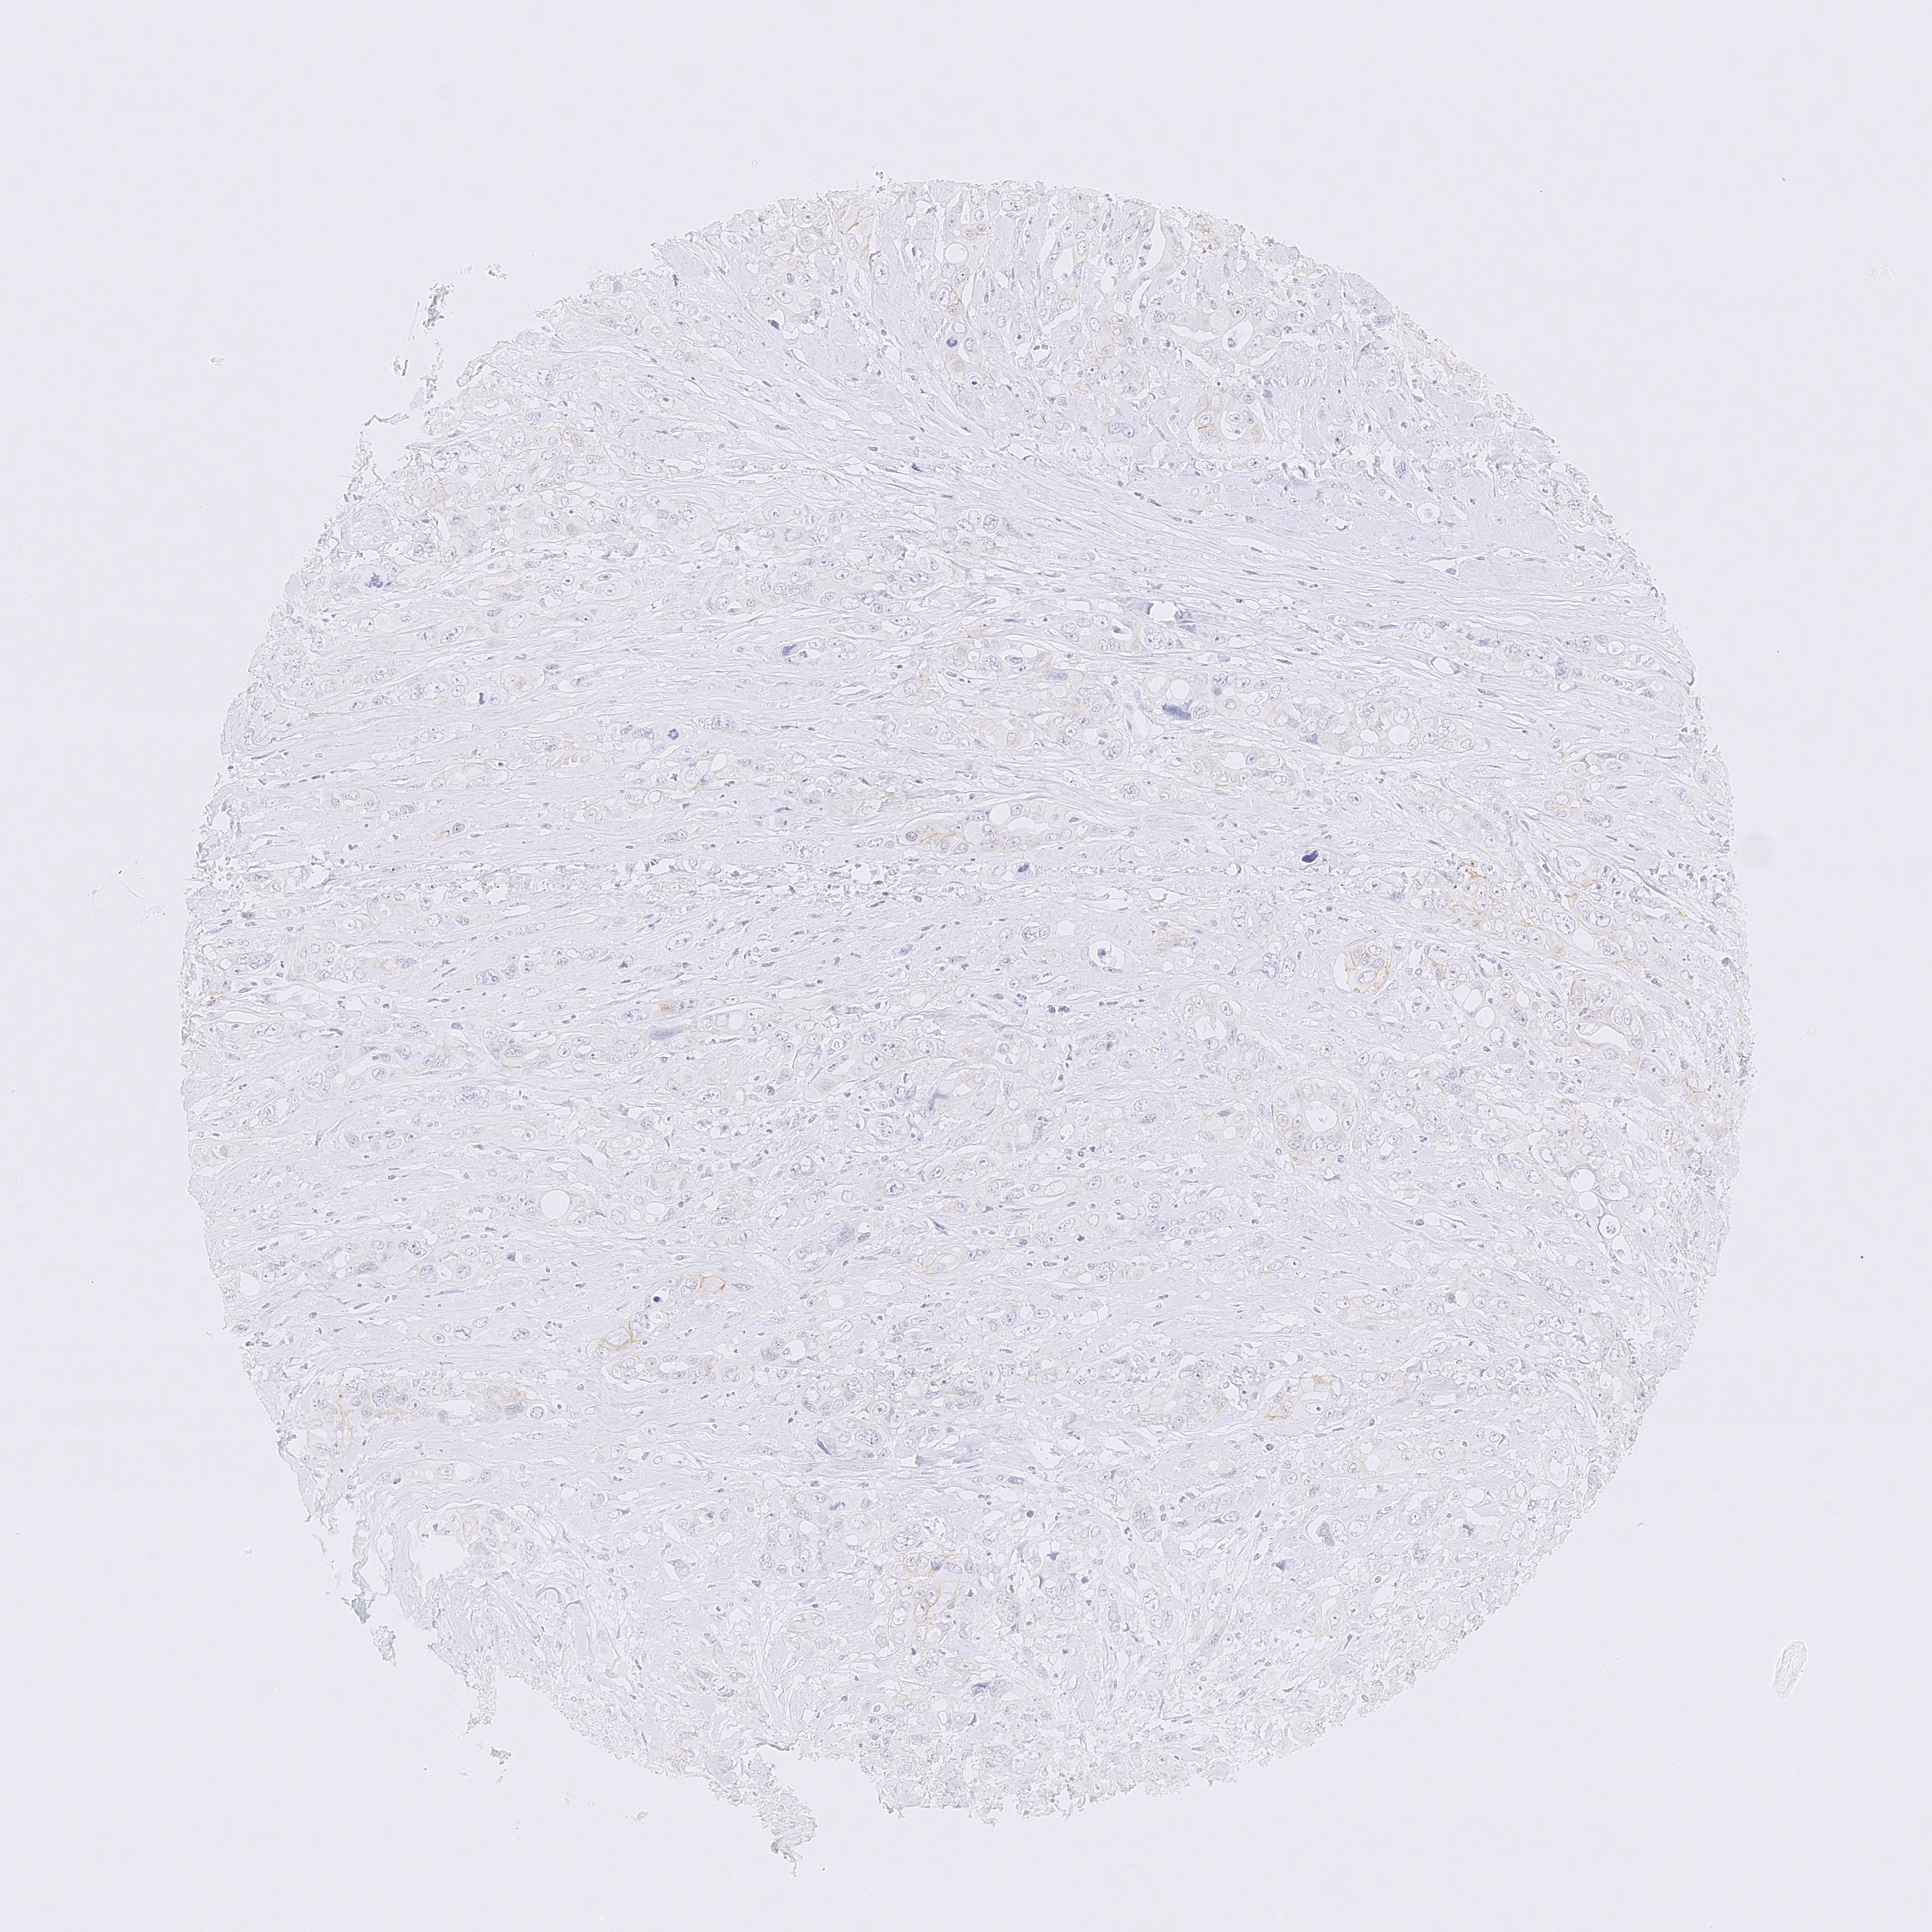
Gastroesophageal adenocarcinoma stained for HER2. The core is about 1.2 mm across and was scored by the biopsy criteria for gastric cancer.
HER2 IHC score: 0 (negative).